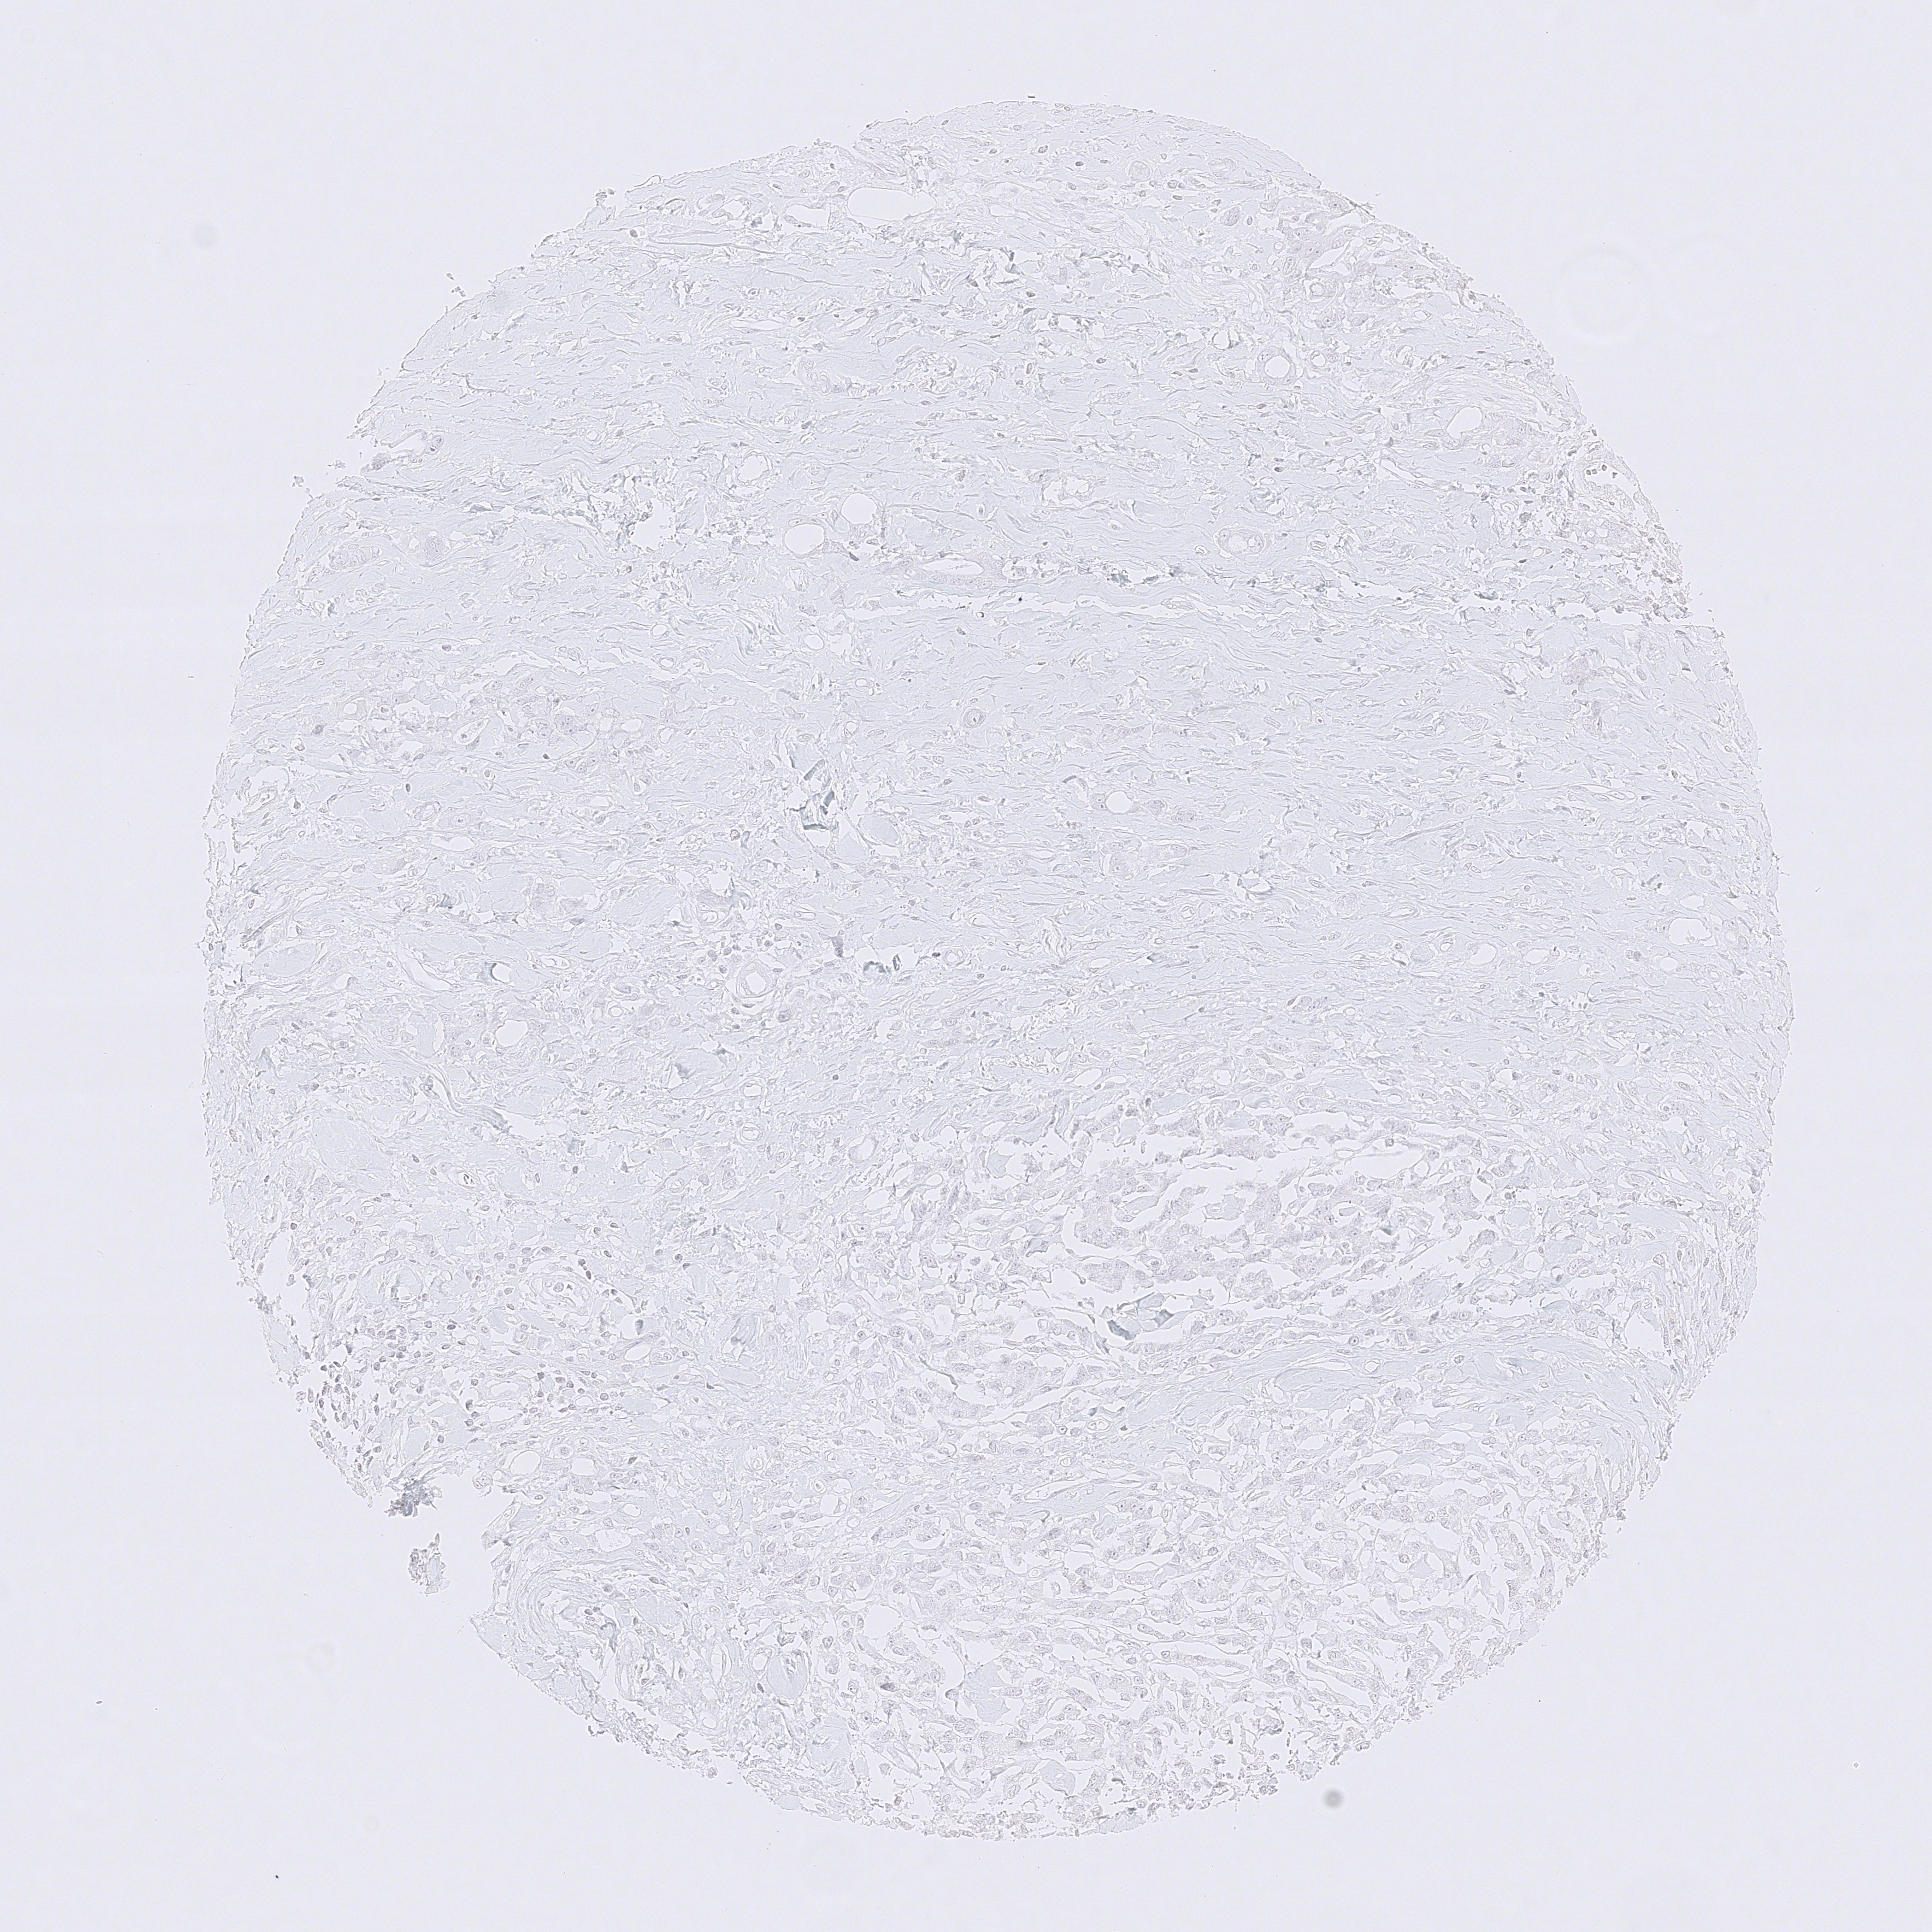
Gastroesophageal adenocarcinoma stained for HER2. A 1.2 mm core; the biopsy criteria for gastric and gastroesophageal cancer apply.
HER2 IHC score: 0
Interpretation: negative